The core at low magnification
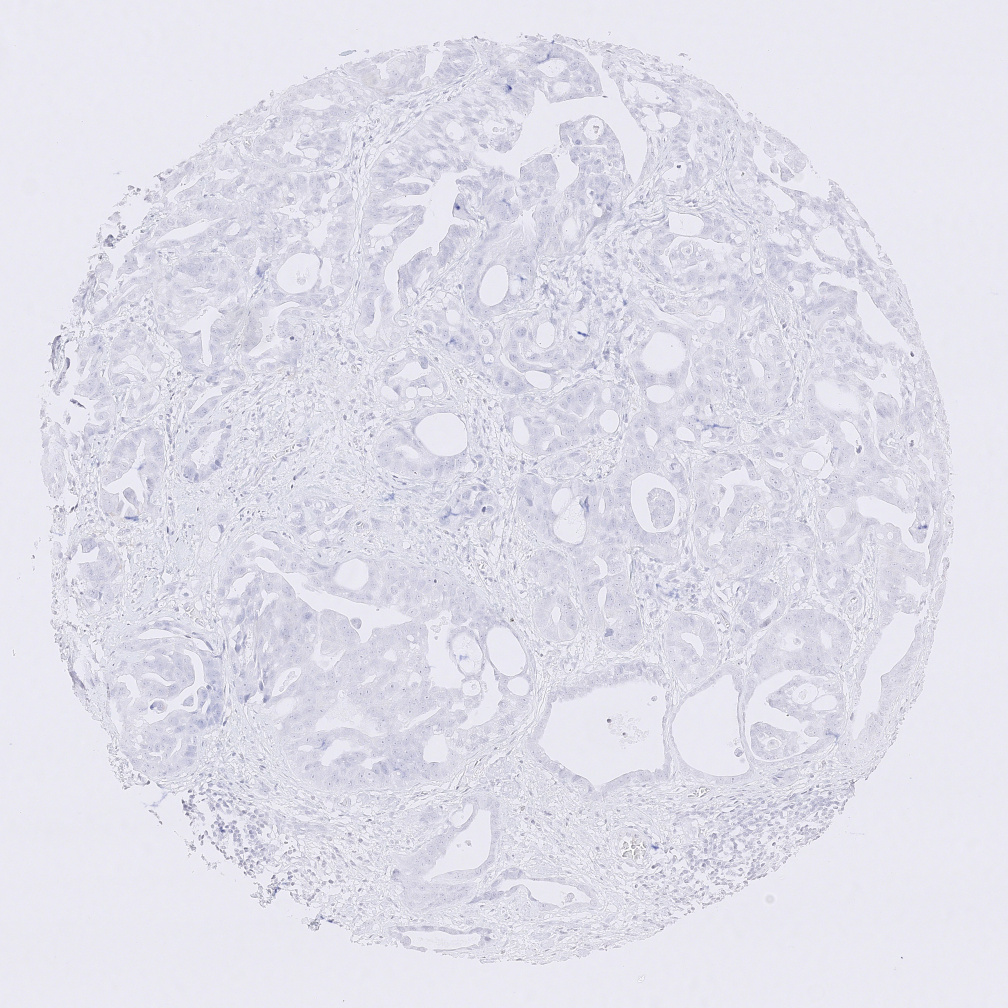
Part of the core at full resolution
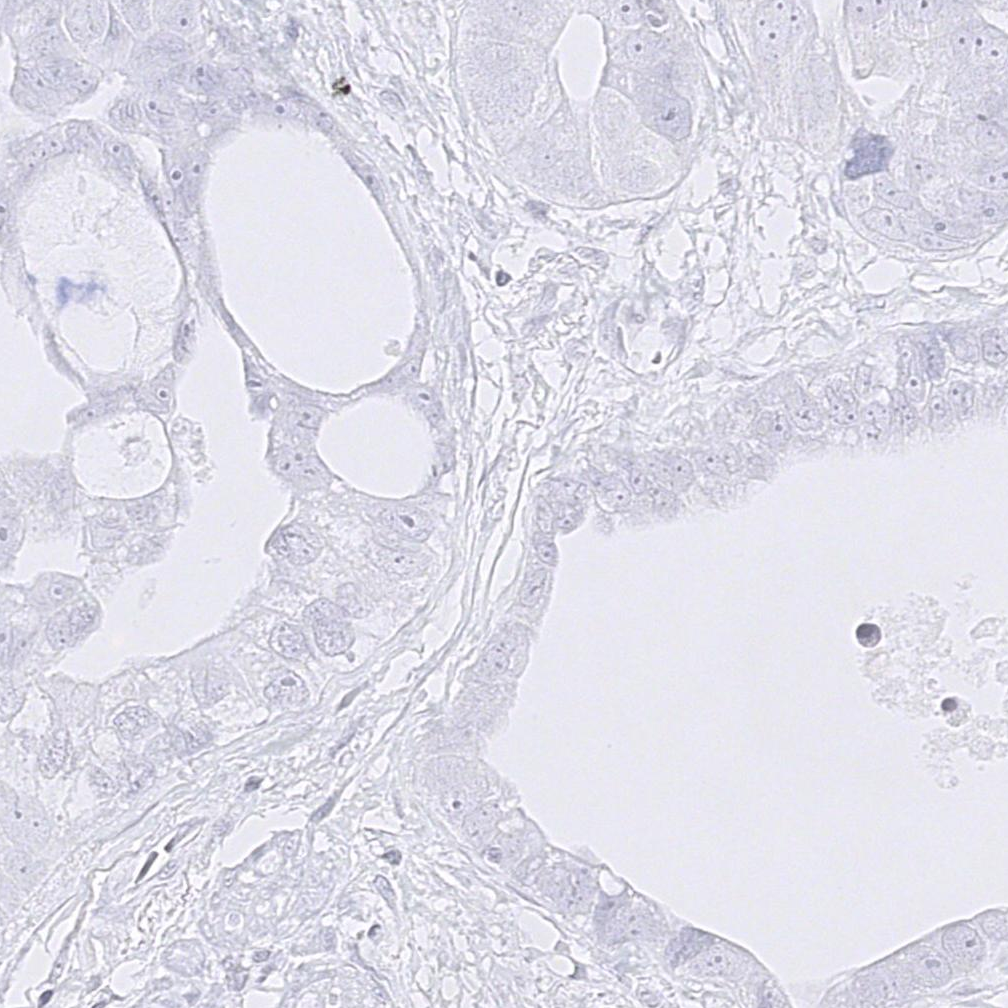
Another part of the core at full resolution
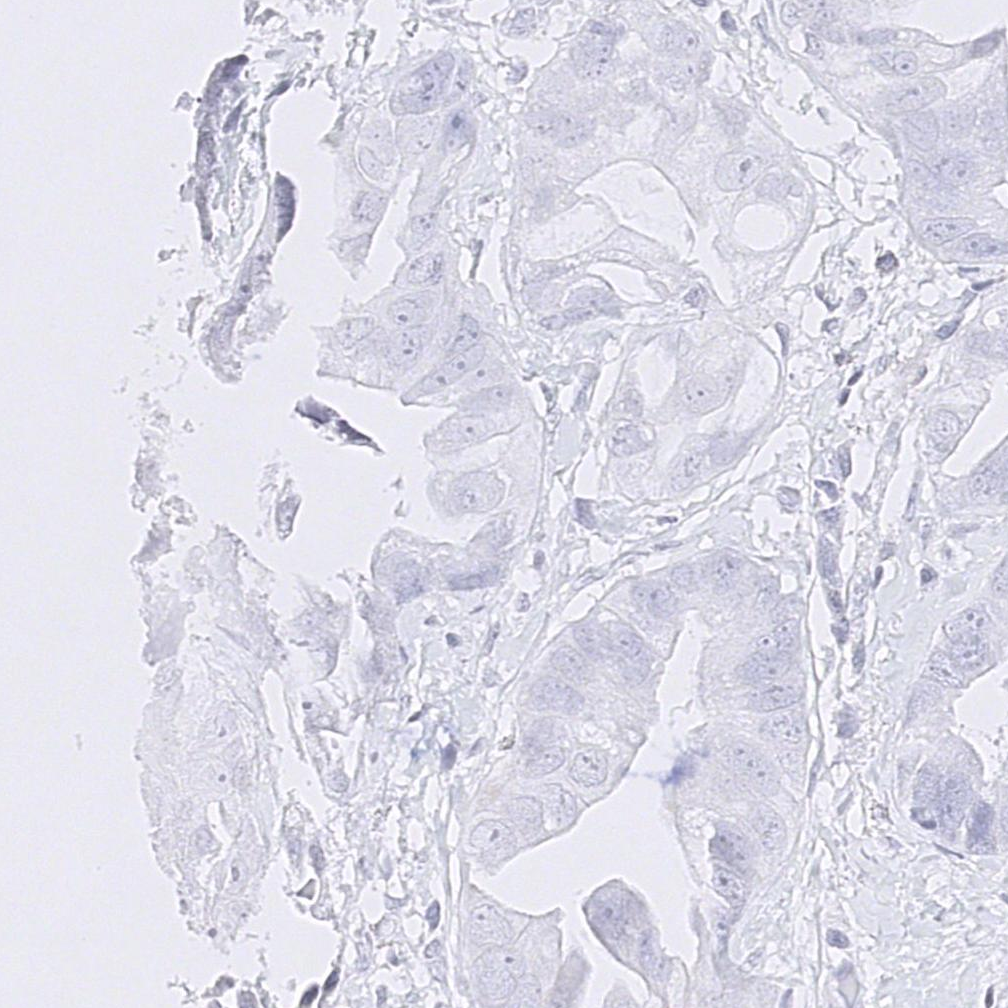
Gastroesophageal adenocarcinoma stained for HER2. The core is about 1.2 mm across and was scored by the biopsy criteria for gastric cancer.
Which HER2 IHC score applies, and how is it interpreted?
Score 0, which is negative.